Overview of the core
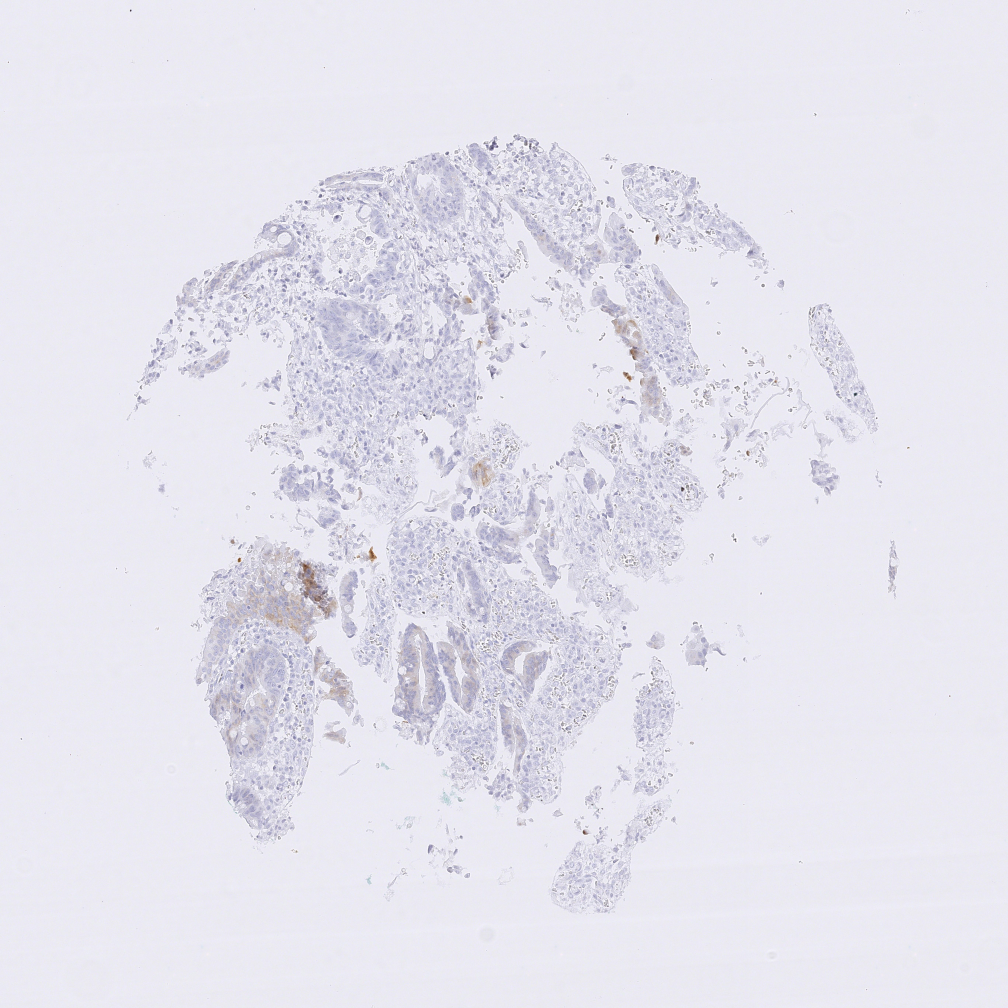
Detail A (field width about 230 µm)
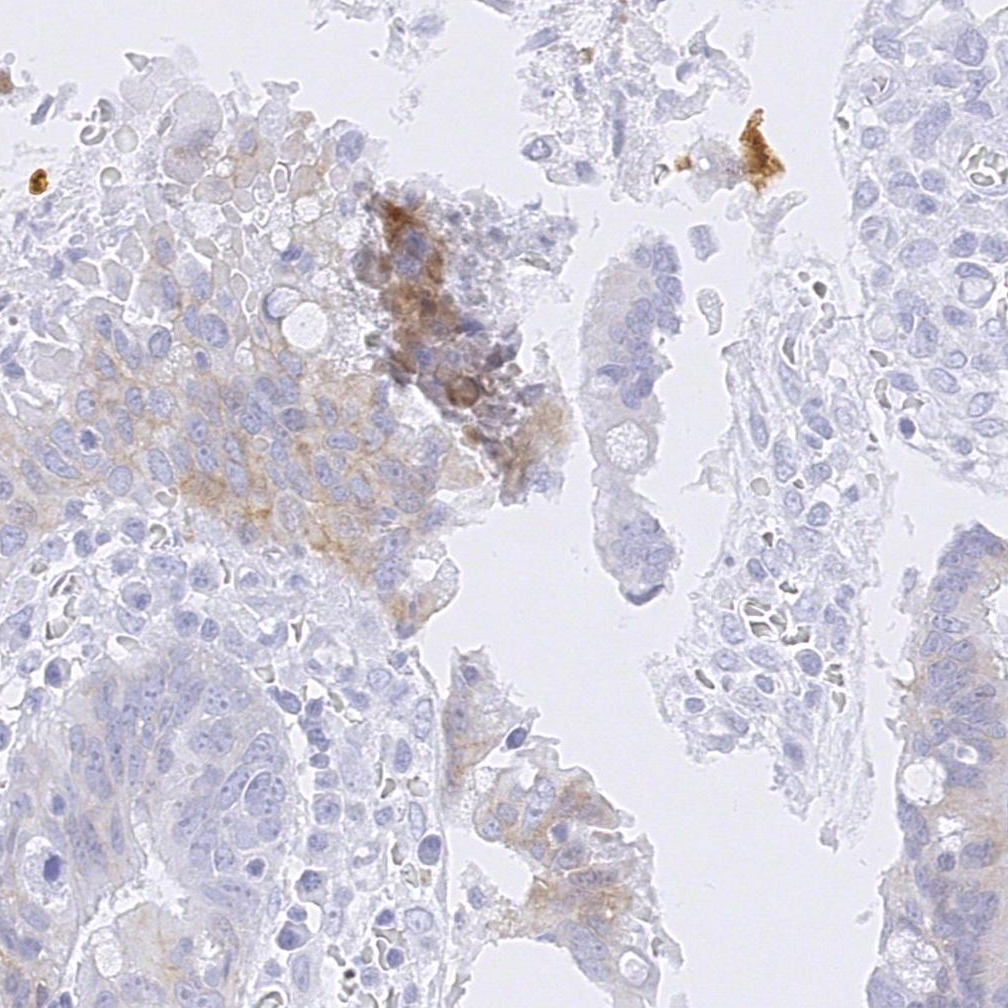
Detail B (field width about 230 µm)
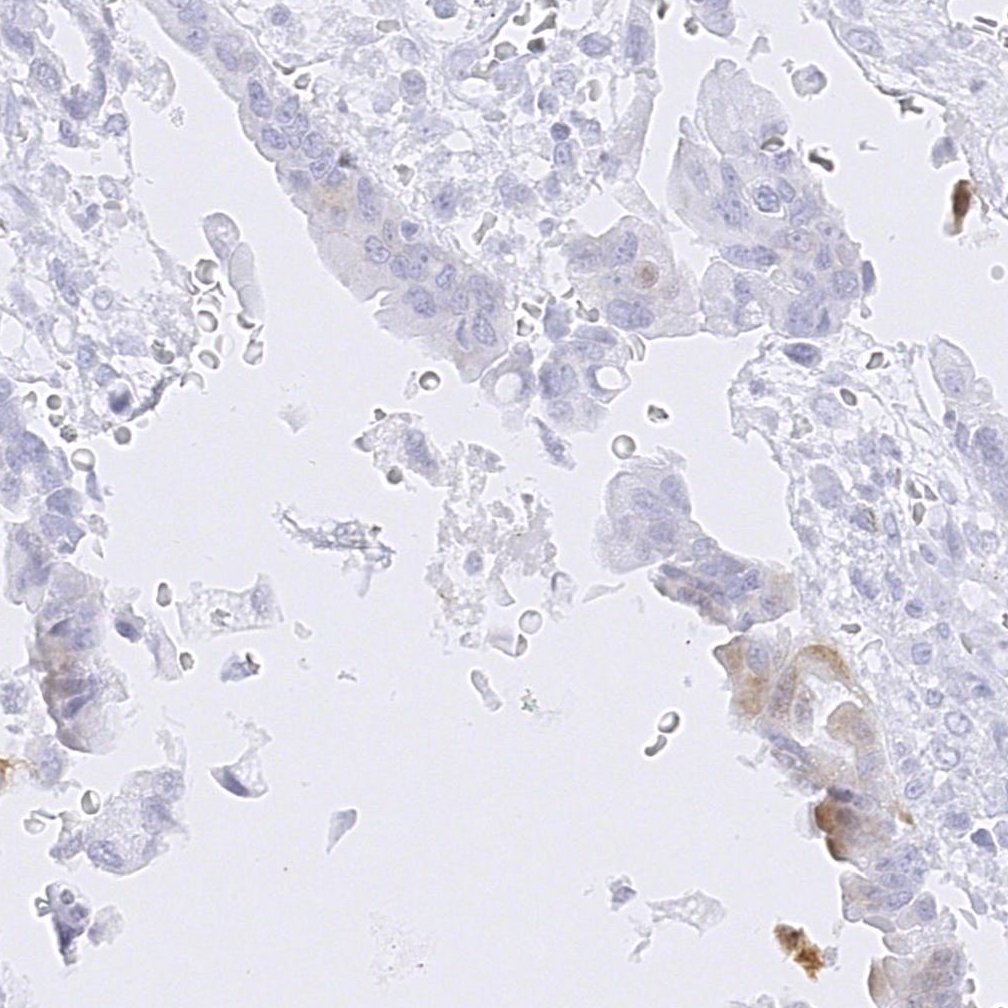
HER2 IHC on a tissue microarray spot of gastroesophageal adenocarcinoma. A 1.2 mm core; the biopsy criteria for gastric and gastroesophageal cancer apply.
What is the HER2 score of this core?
IHC score 0, negative.